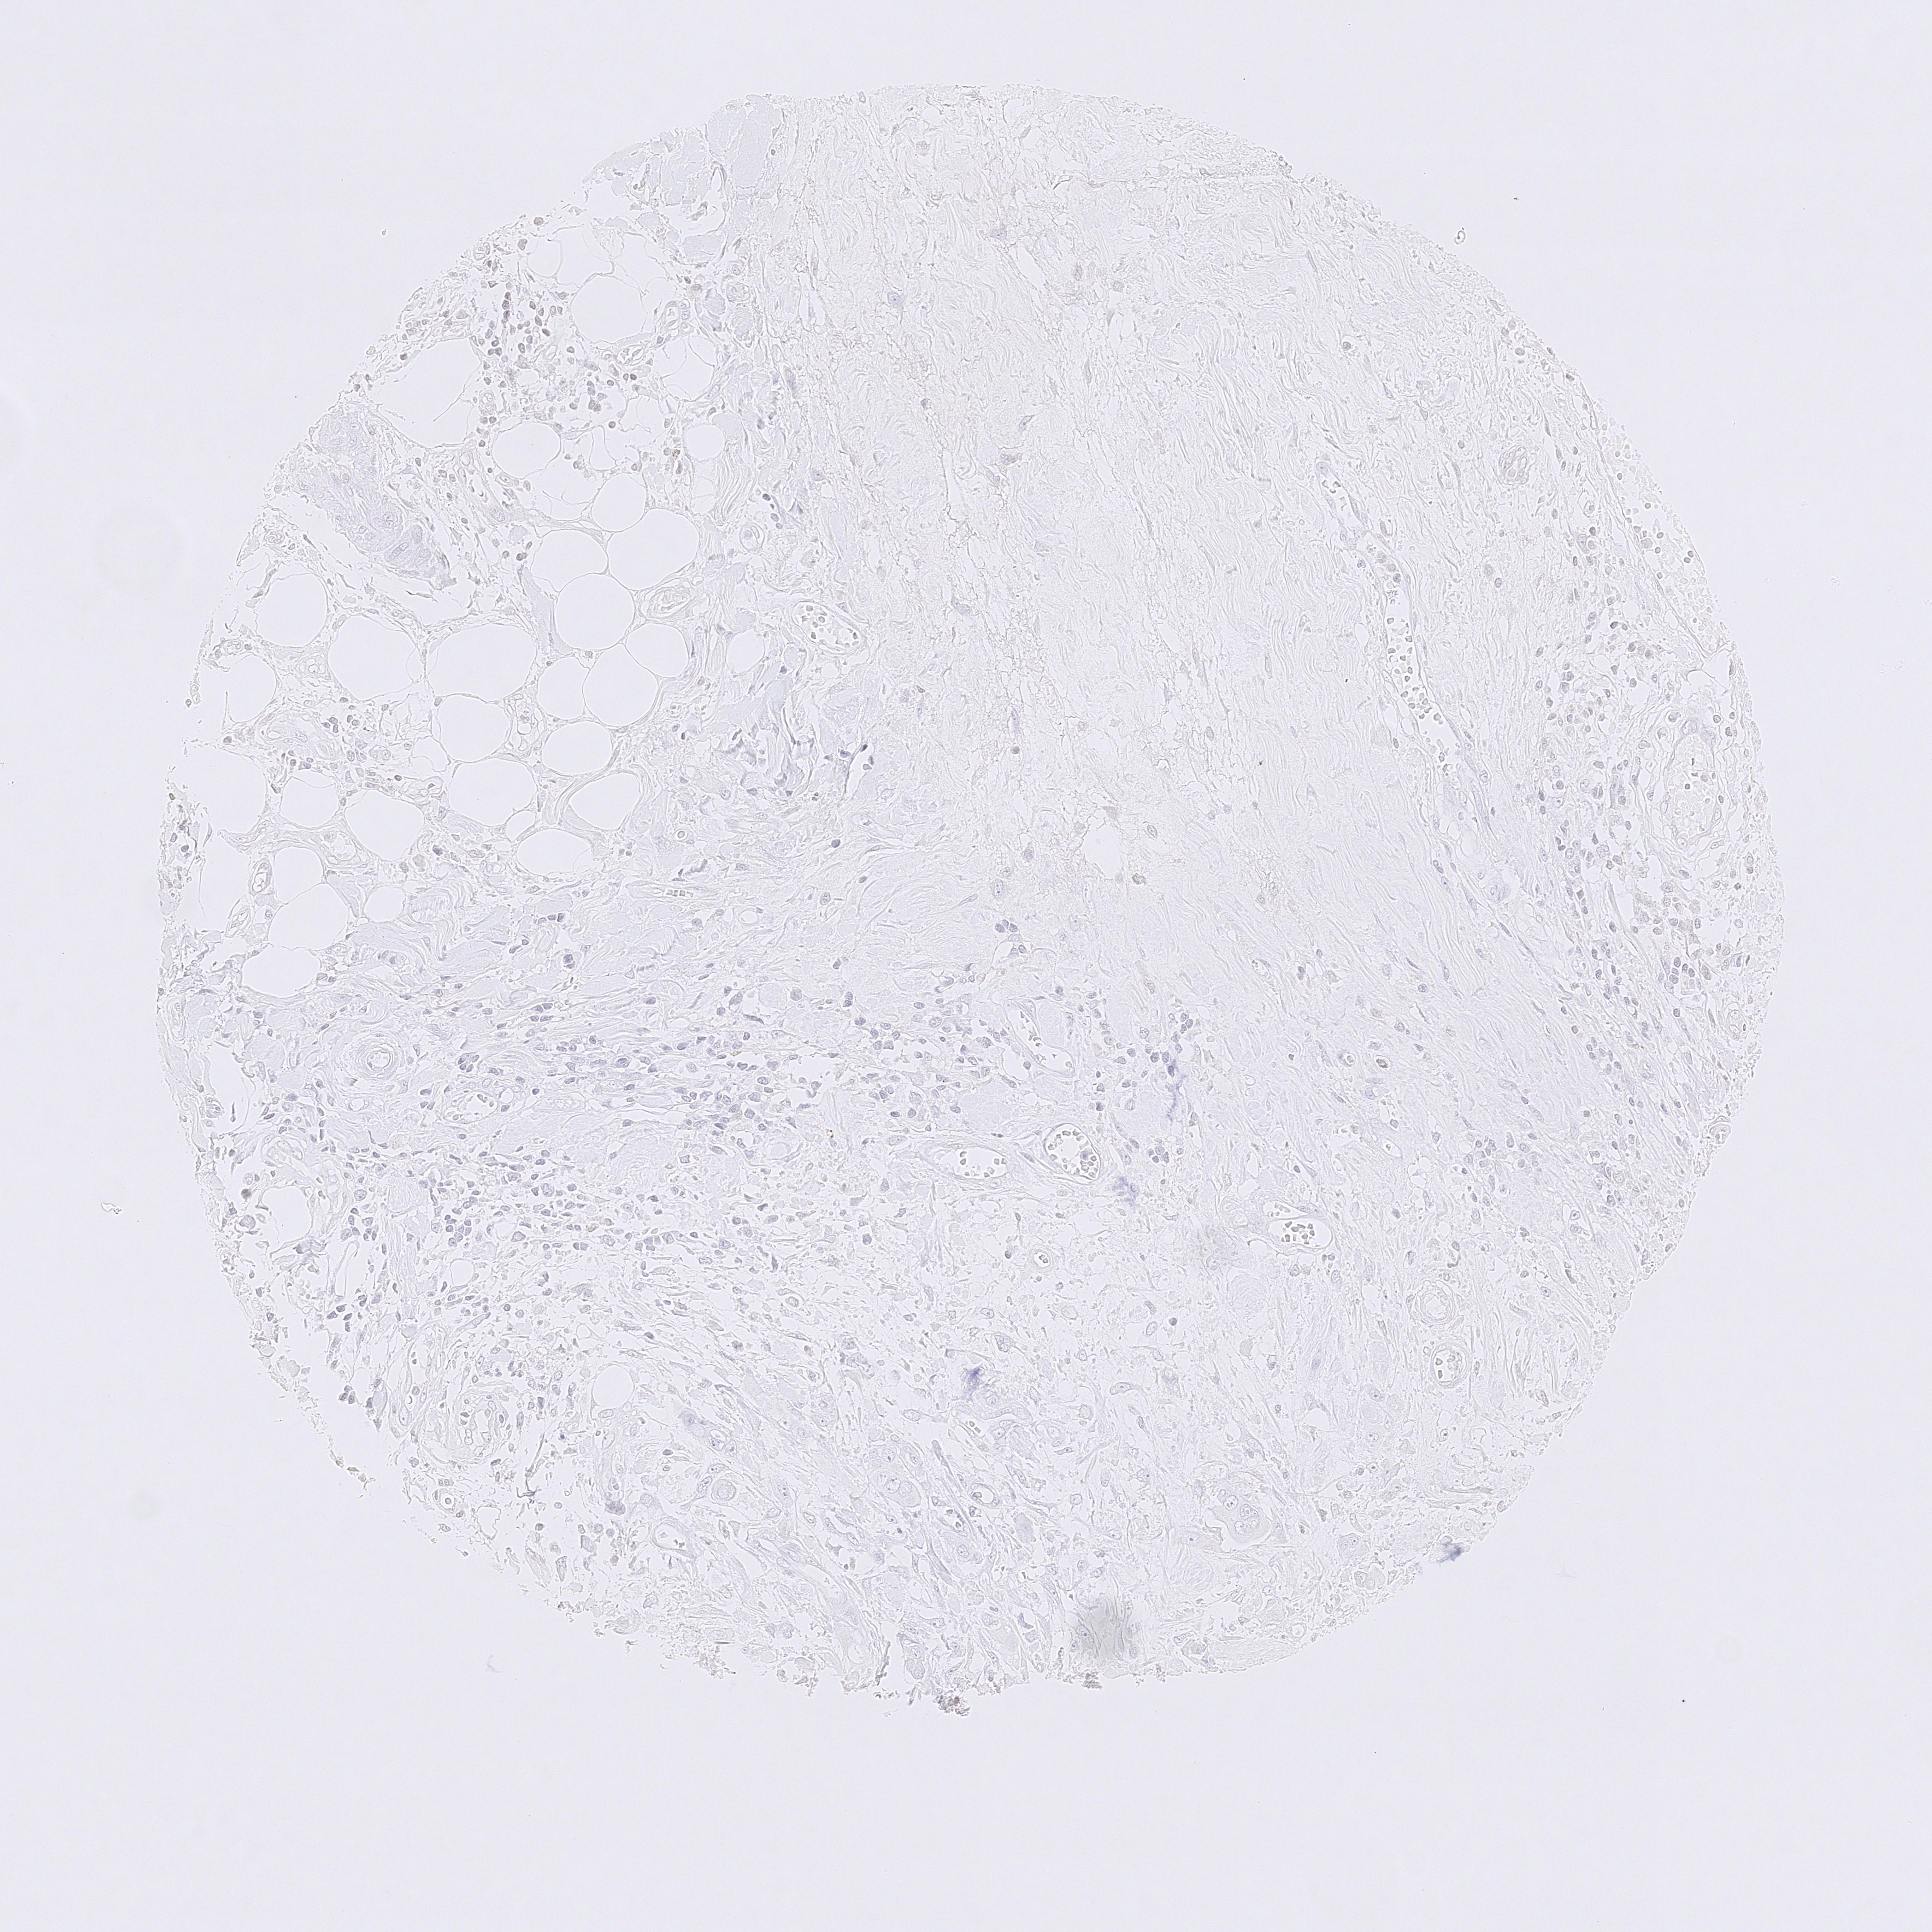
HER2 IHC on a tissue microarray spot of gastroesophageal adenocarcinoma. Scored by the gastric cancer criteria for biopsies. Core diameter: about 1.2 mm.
HER2 score 0, defined as no membrane staining, or staining in fewer than 5 tumor cells. The result is negative.